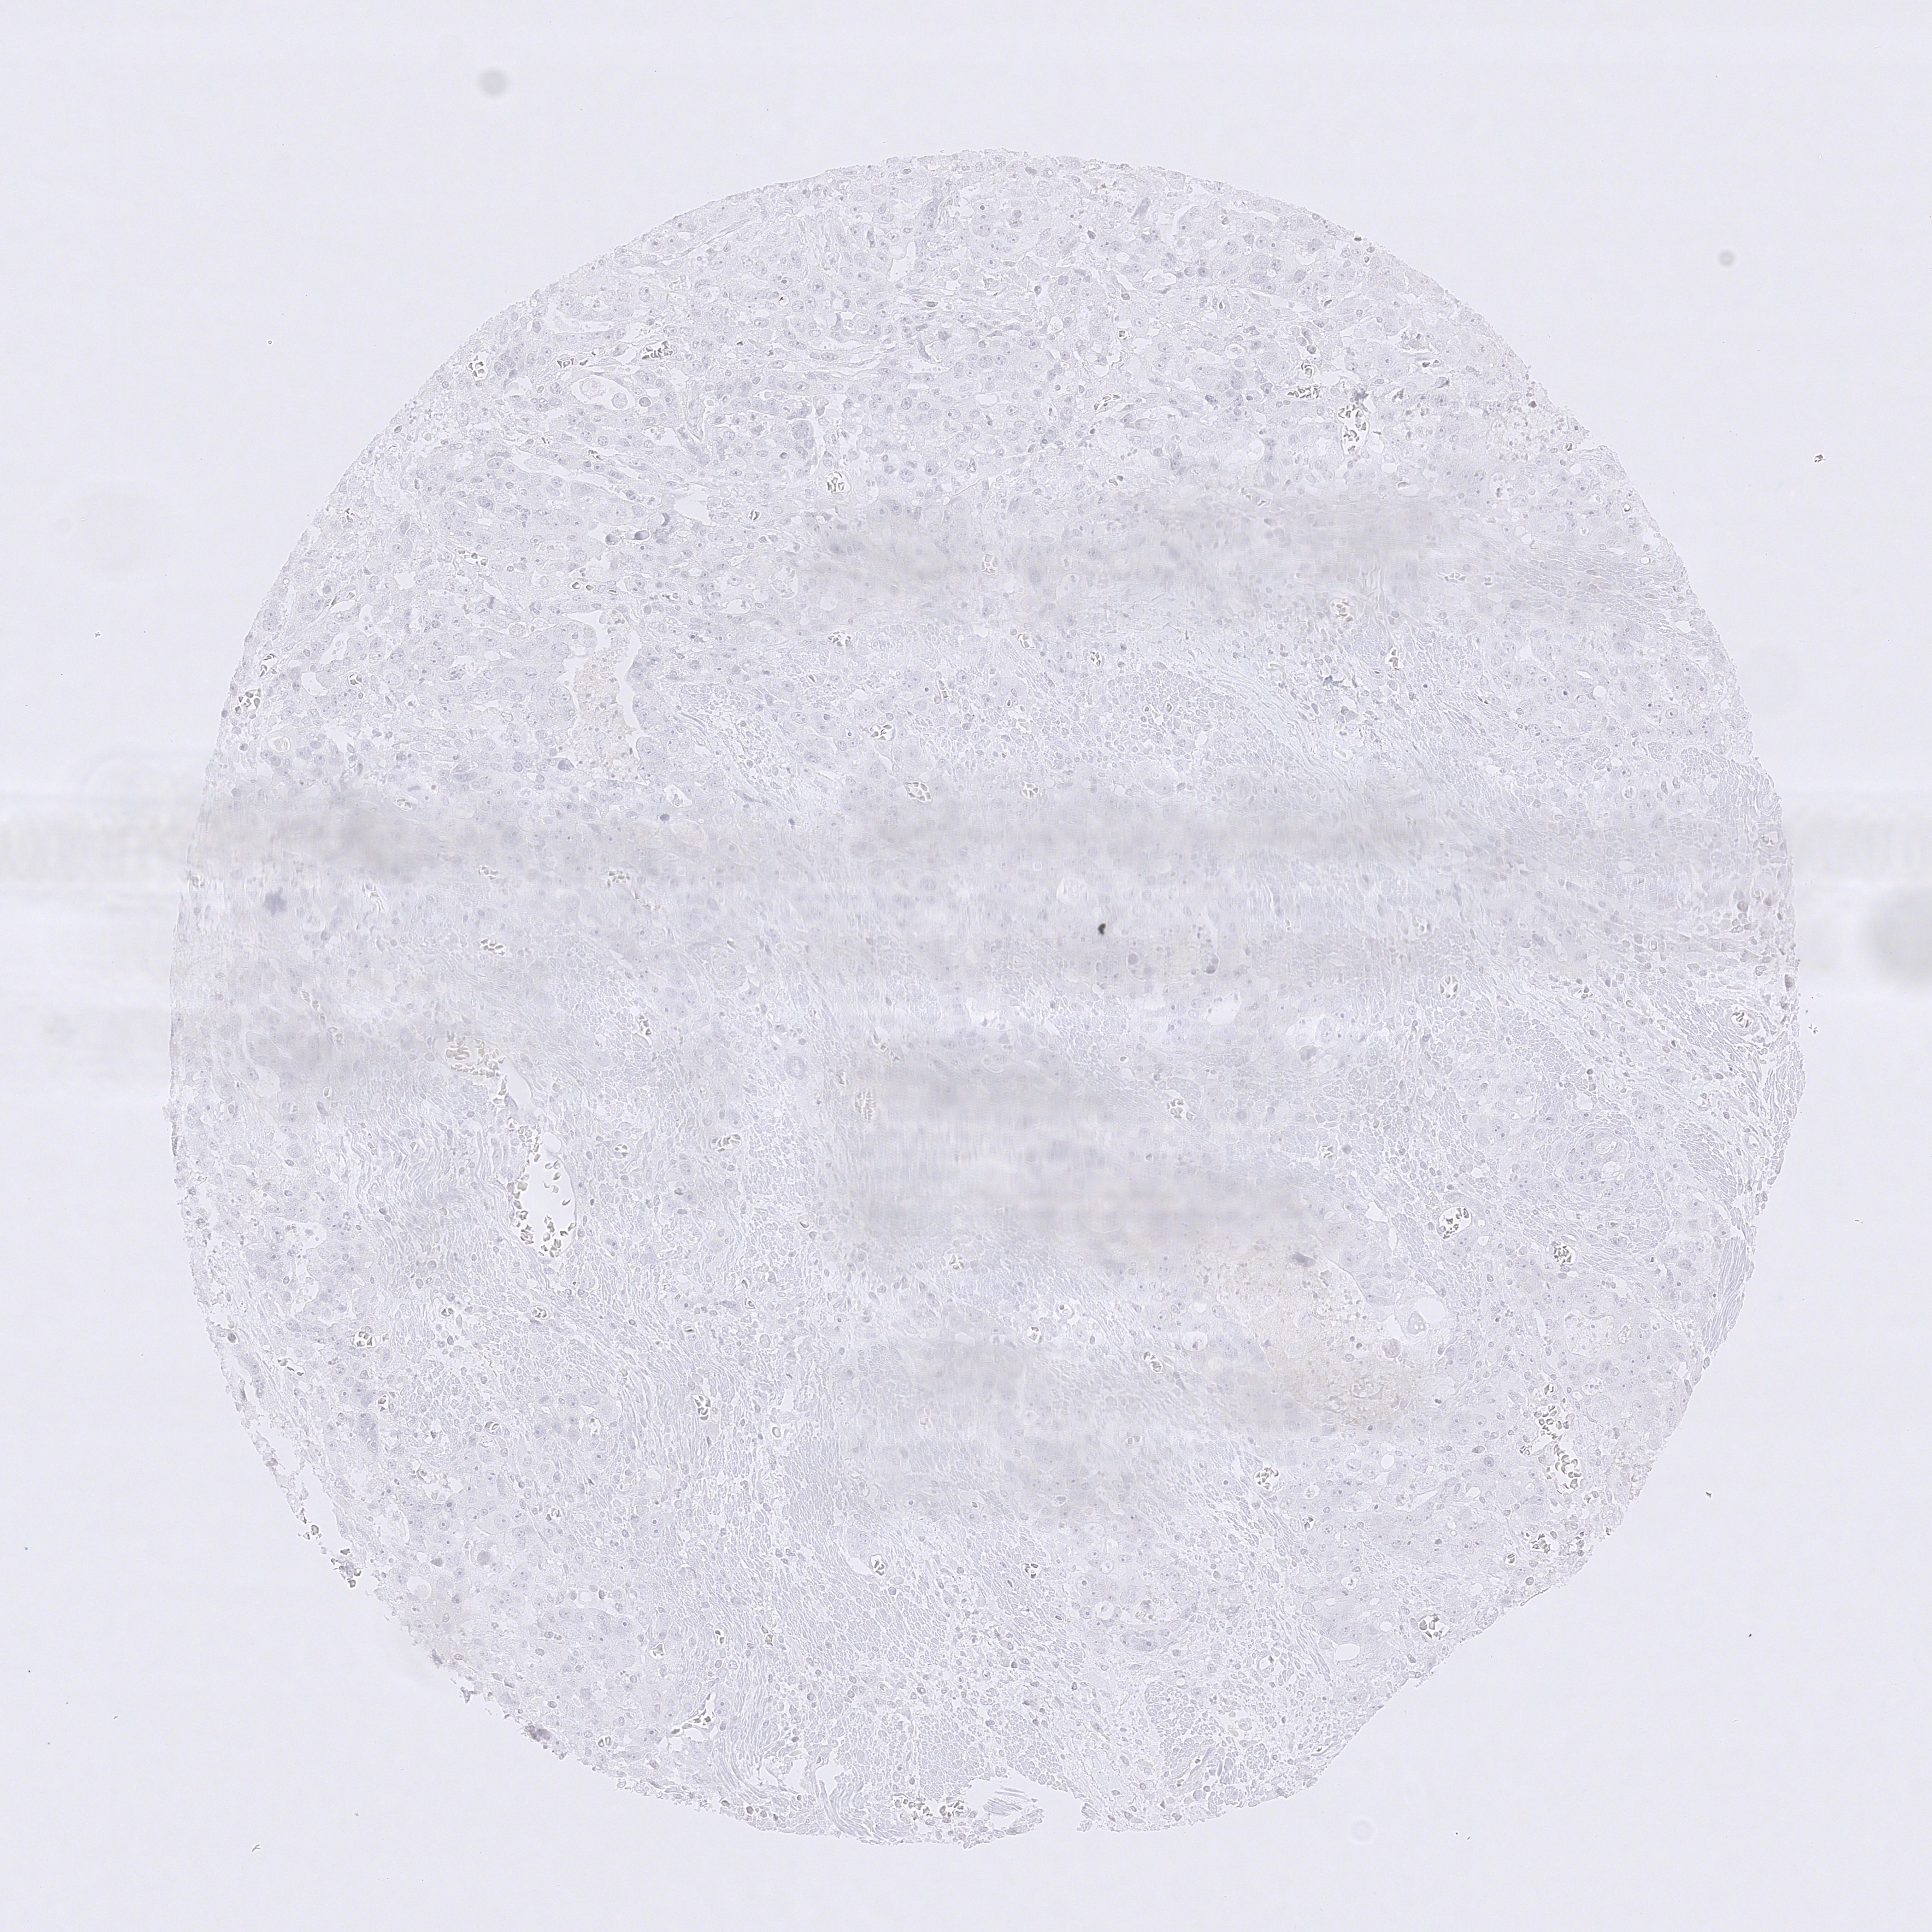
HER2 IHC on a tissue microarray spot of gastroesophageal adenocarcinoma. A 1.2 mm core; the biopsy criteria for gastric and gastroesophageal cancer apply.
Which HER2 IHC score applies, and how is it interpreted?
IHC score: 0 (negative).